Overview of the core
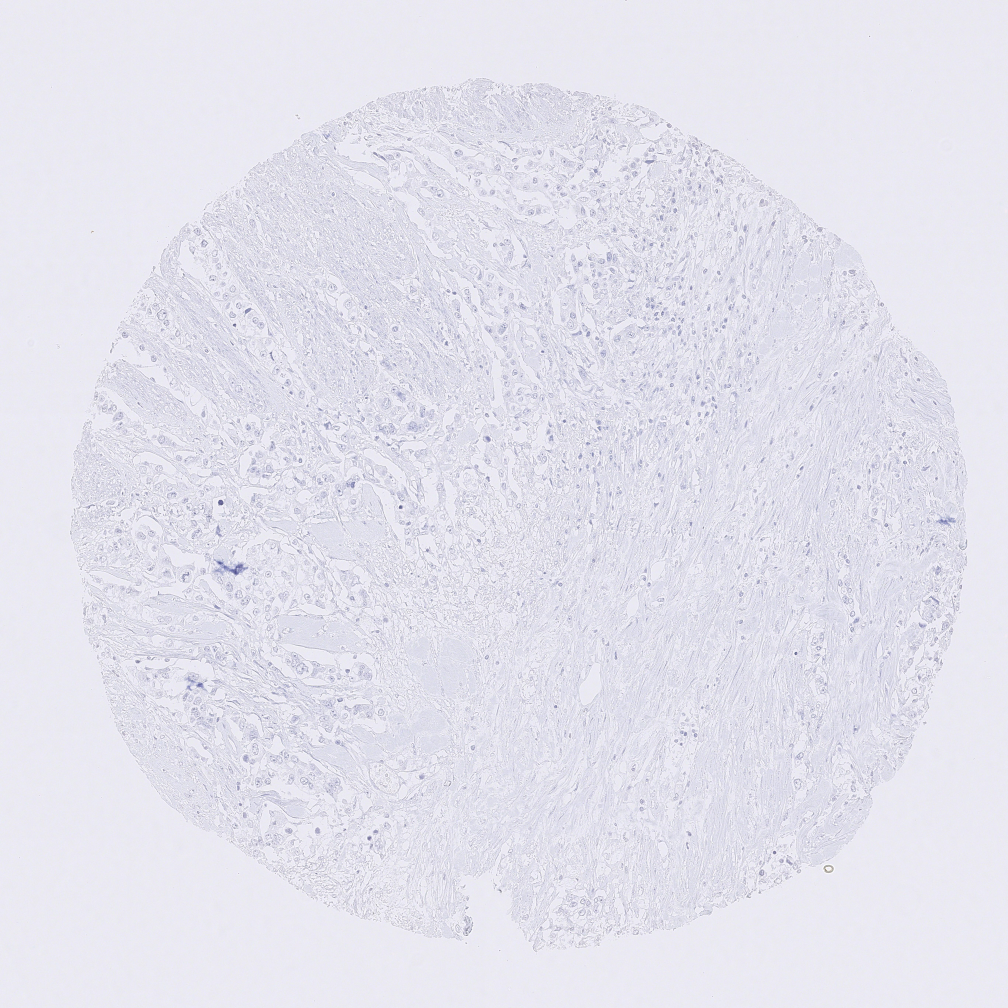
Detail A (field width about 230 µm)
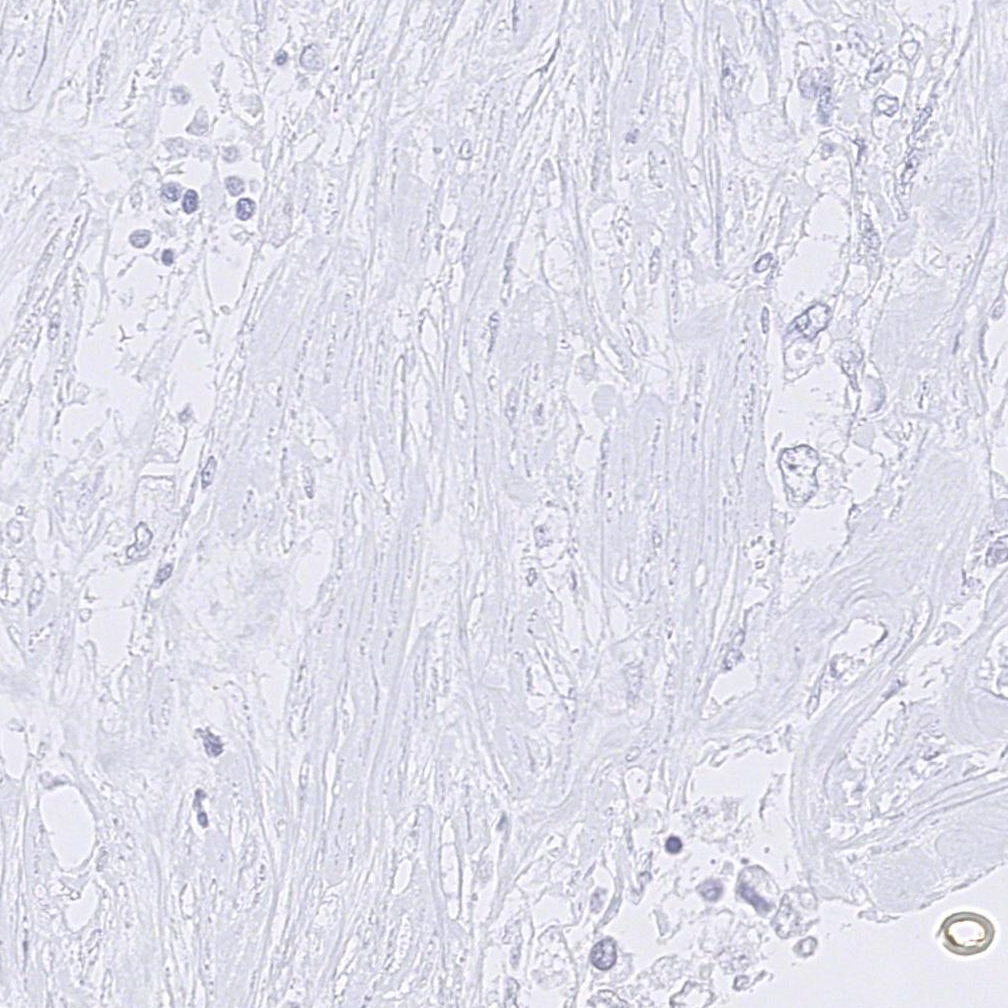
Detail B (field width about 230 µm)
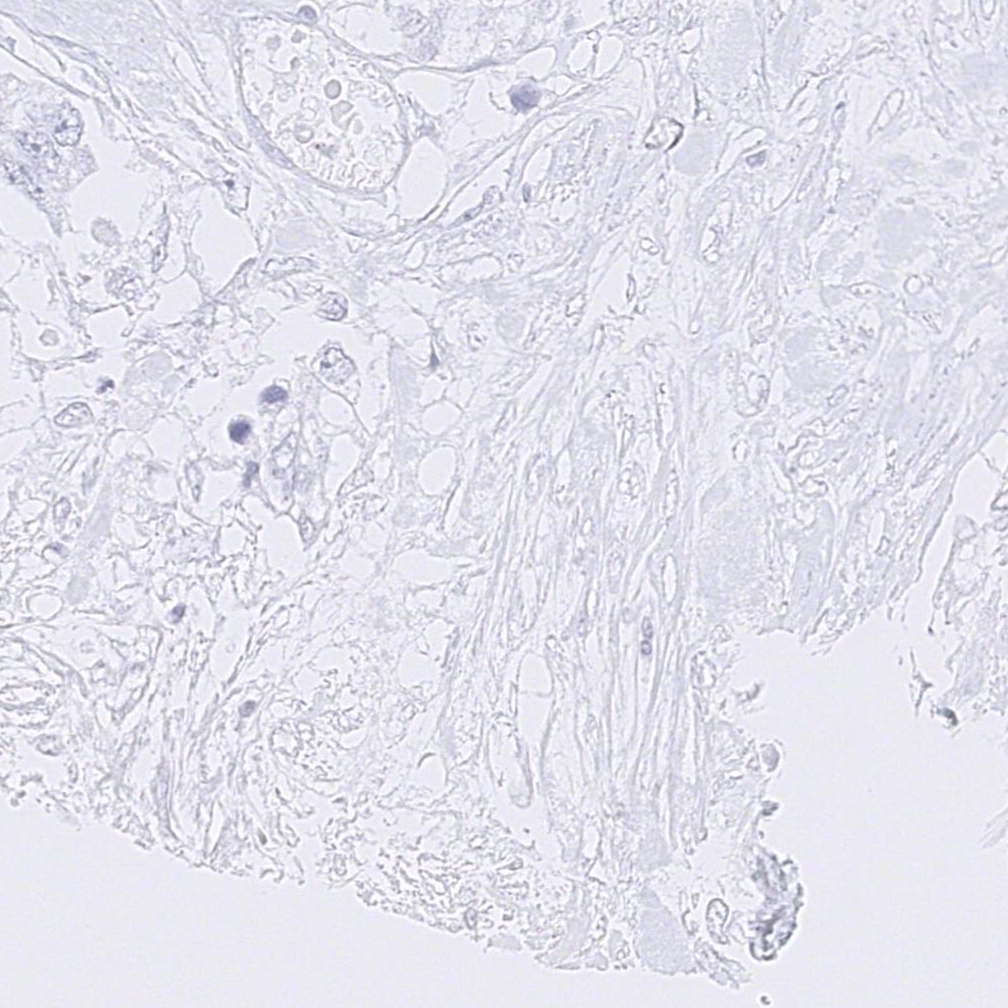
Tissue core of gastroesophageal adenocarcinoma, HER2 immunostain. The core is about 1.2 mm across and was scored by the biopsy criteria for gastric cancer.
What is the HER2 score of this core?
IHC score: 0 (negative).